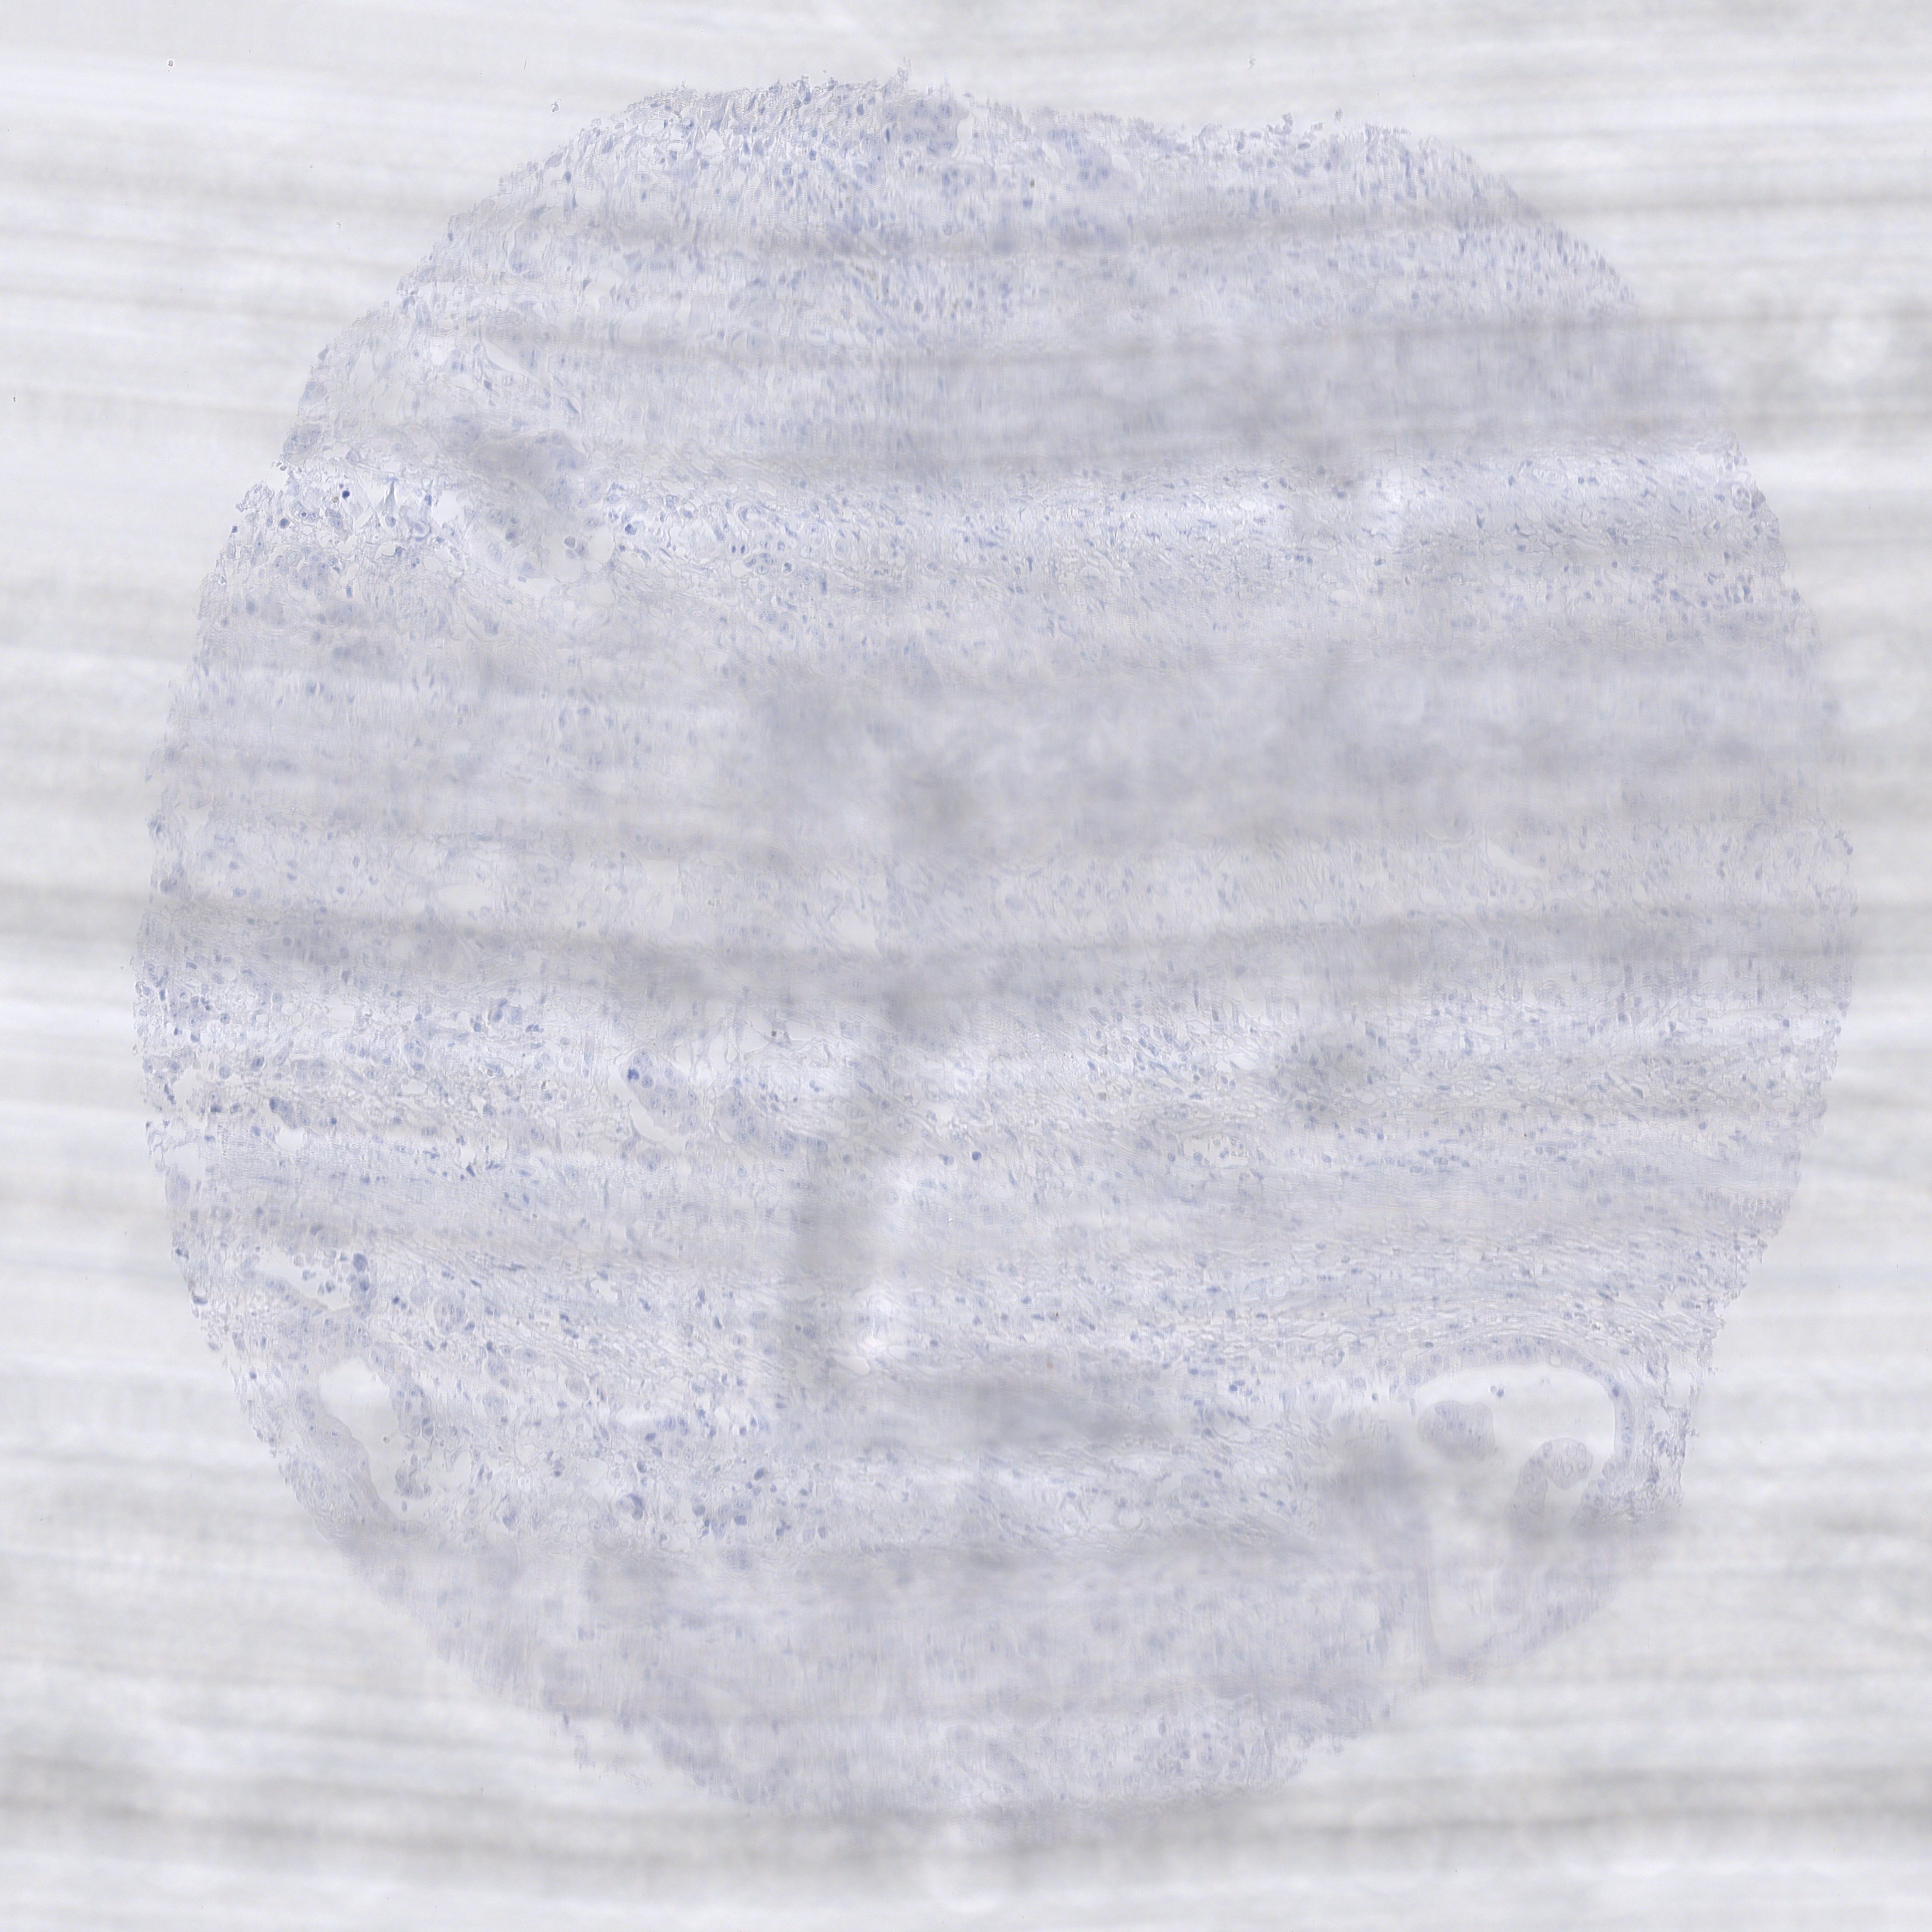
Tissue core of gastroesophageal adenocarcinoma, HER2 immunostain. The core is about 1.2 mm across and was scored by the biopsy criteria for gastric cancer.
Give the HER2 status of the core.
HER2 status: negative.